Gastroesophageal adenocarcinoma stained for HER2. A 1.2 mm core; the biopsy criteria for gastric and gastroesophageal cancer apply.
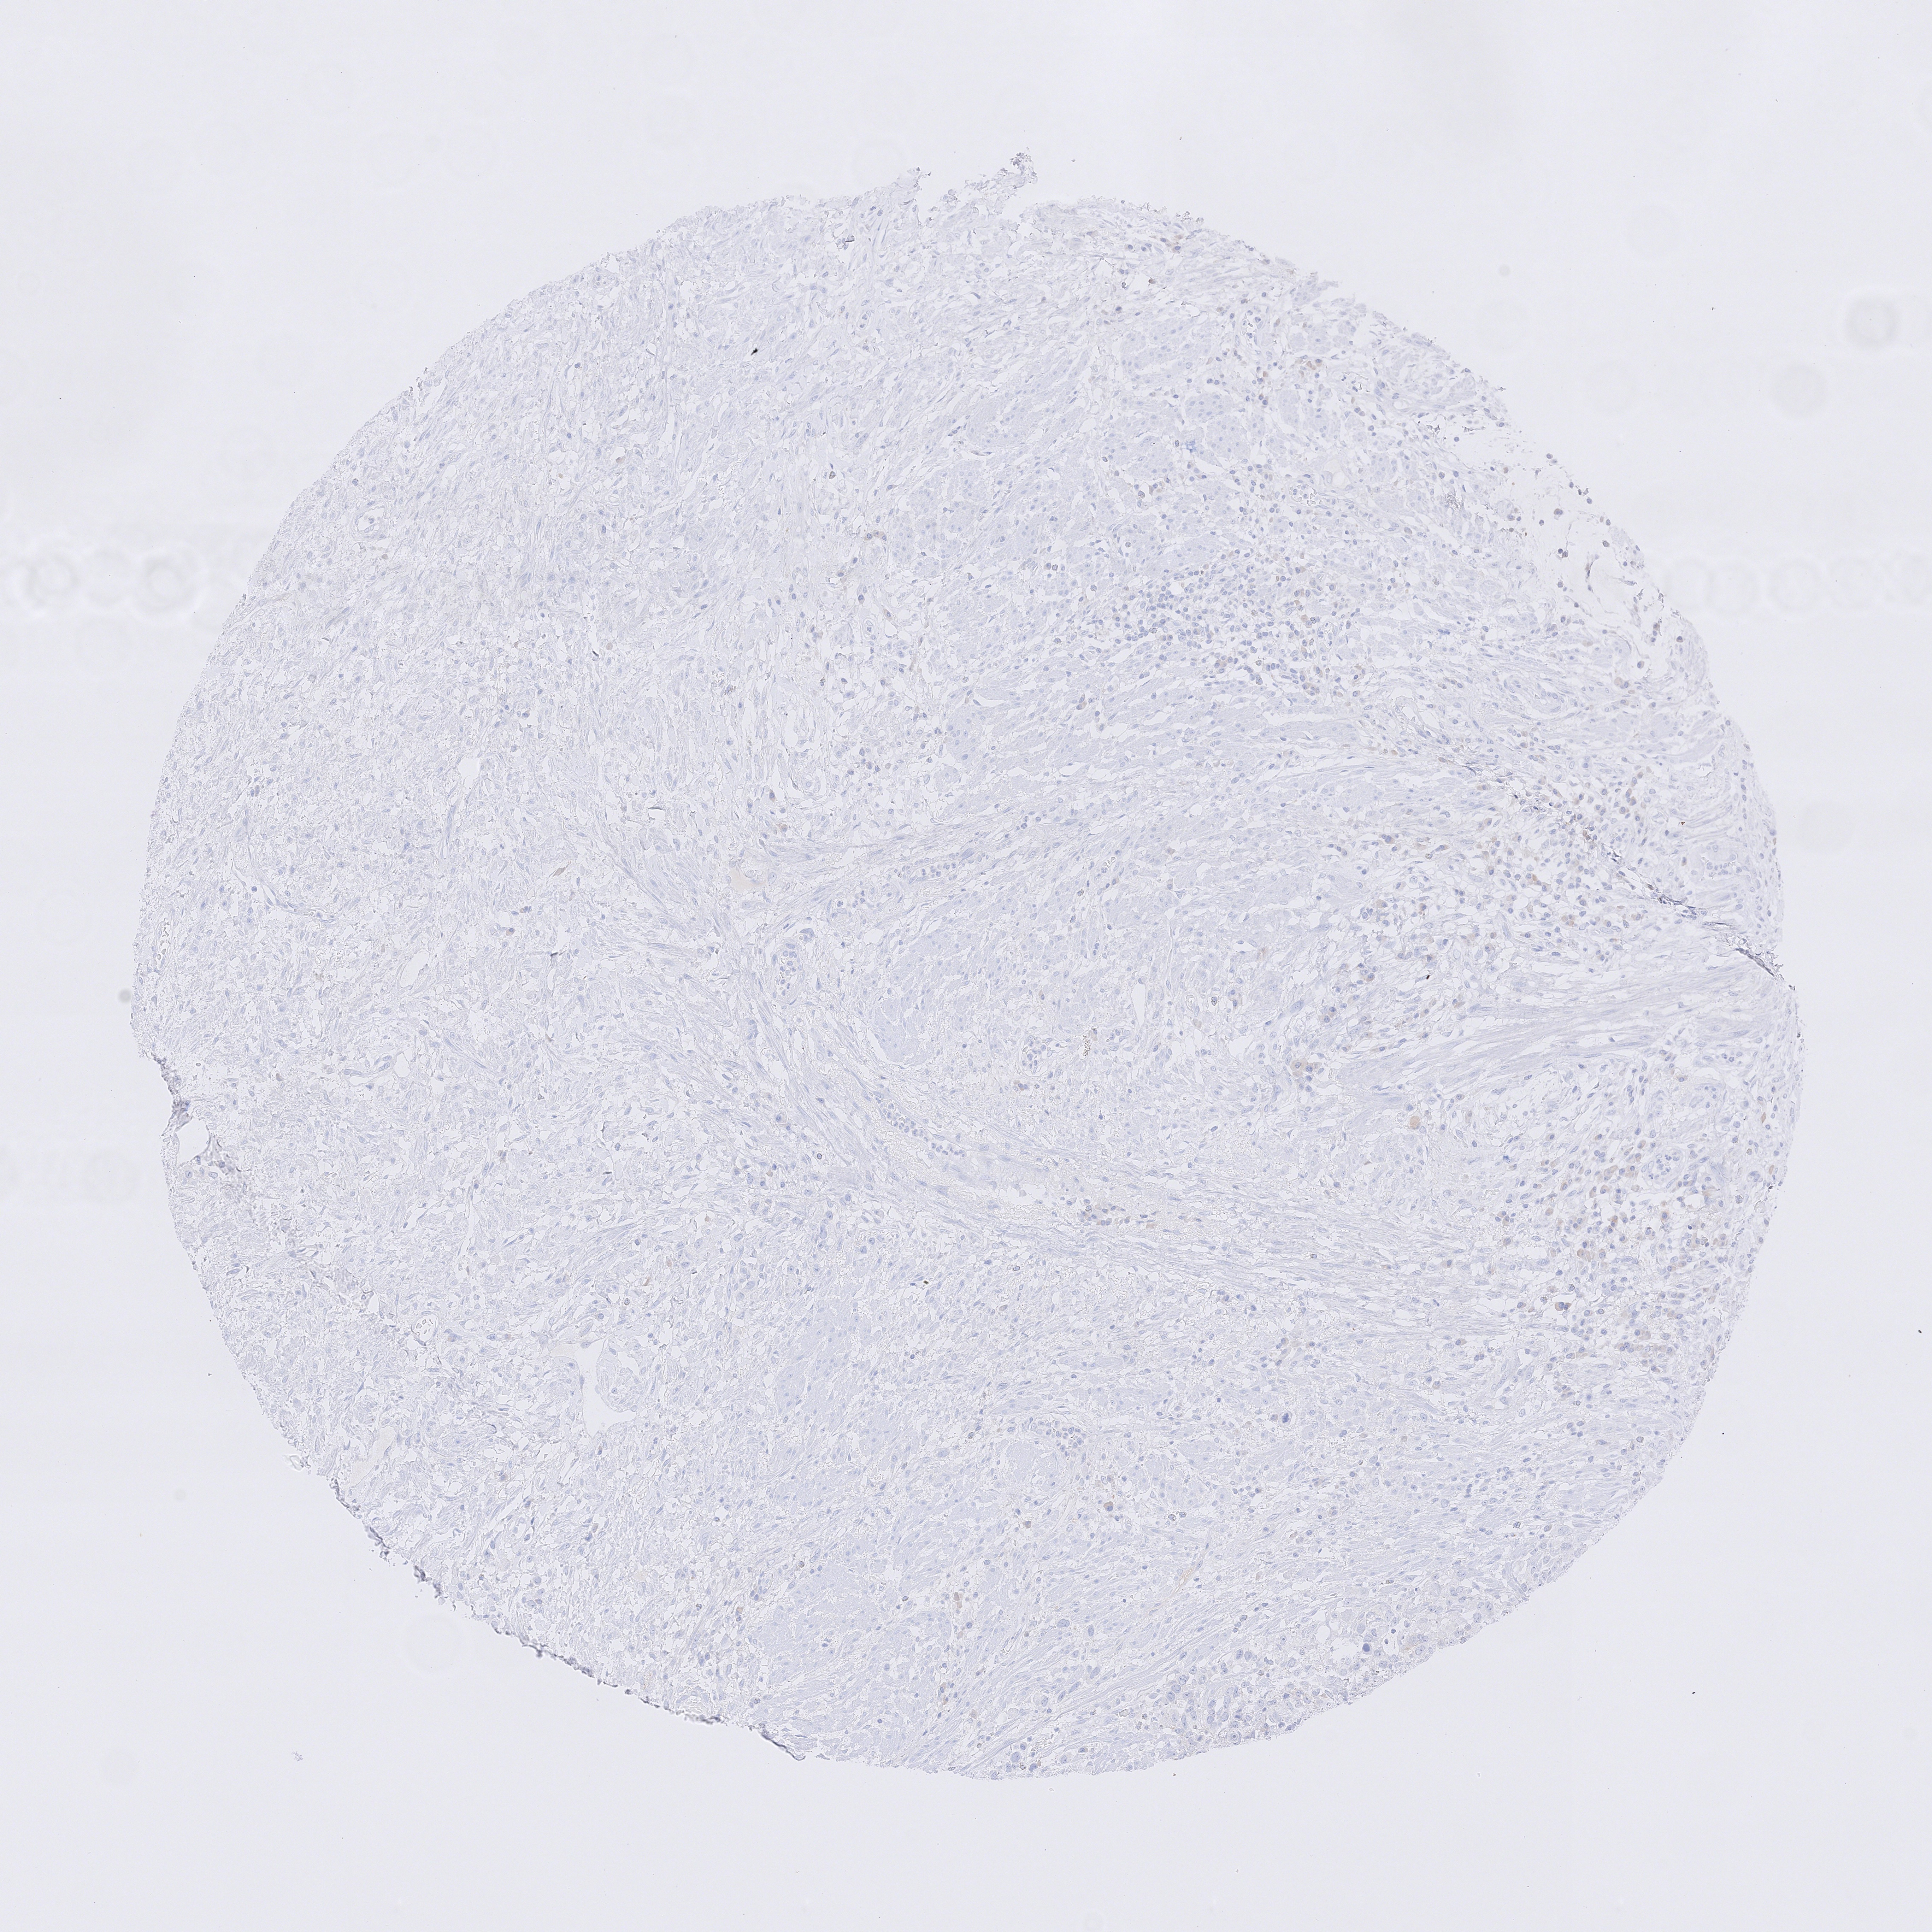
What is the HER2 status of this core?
HER2 status: negative.